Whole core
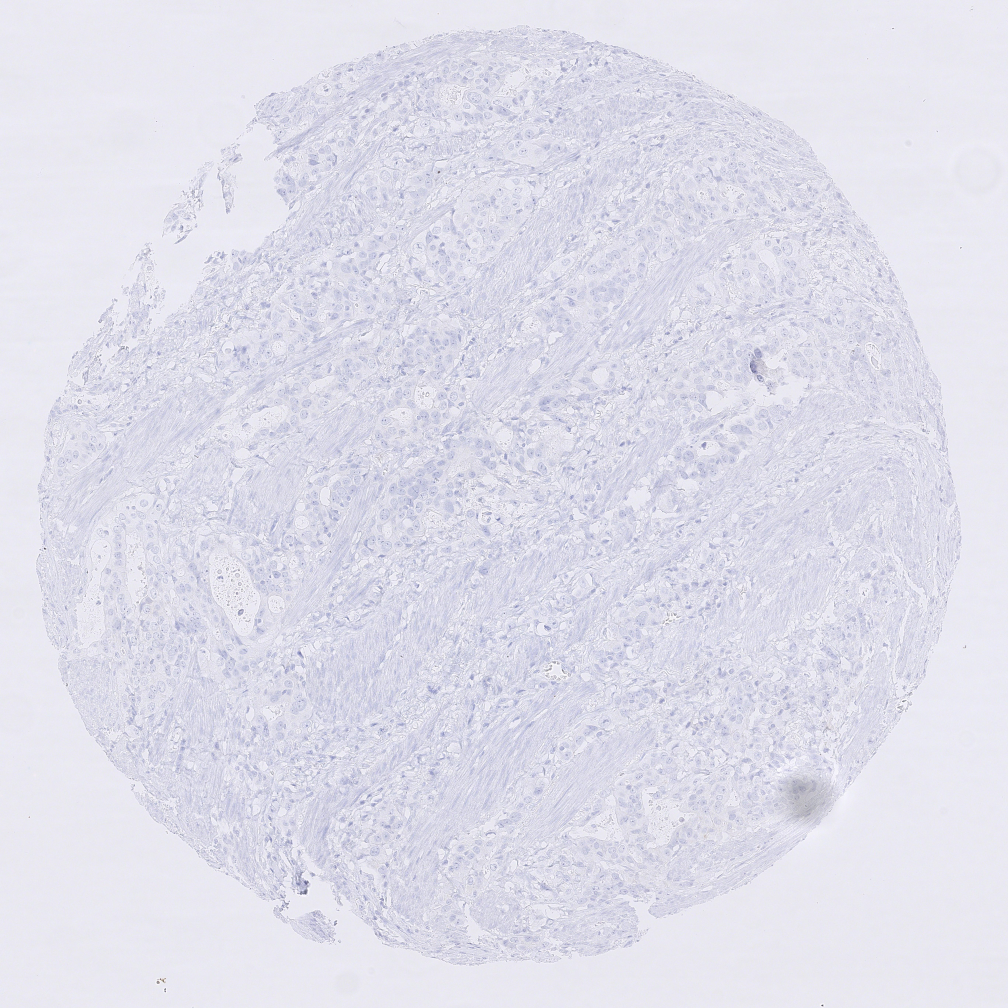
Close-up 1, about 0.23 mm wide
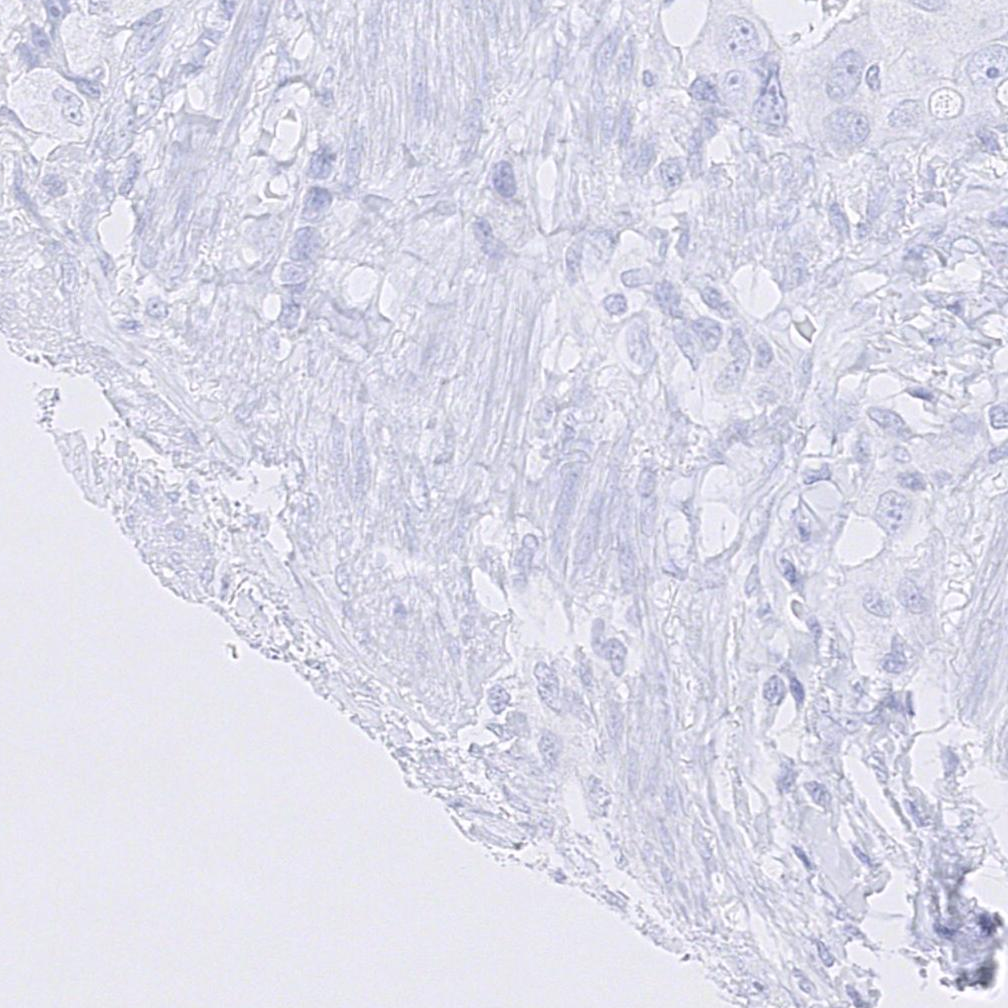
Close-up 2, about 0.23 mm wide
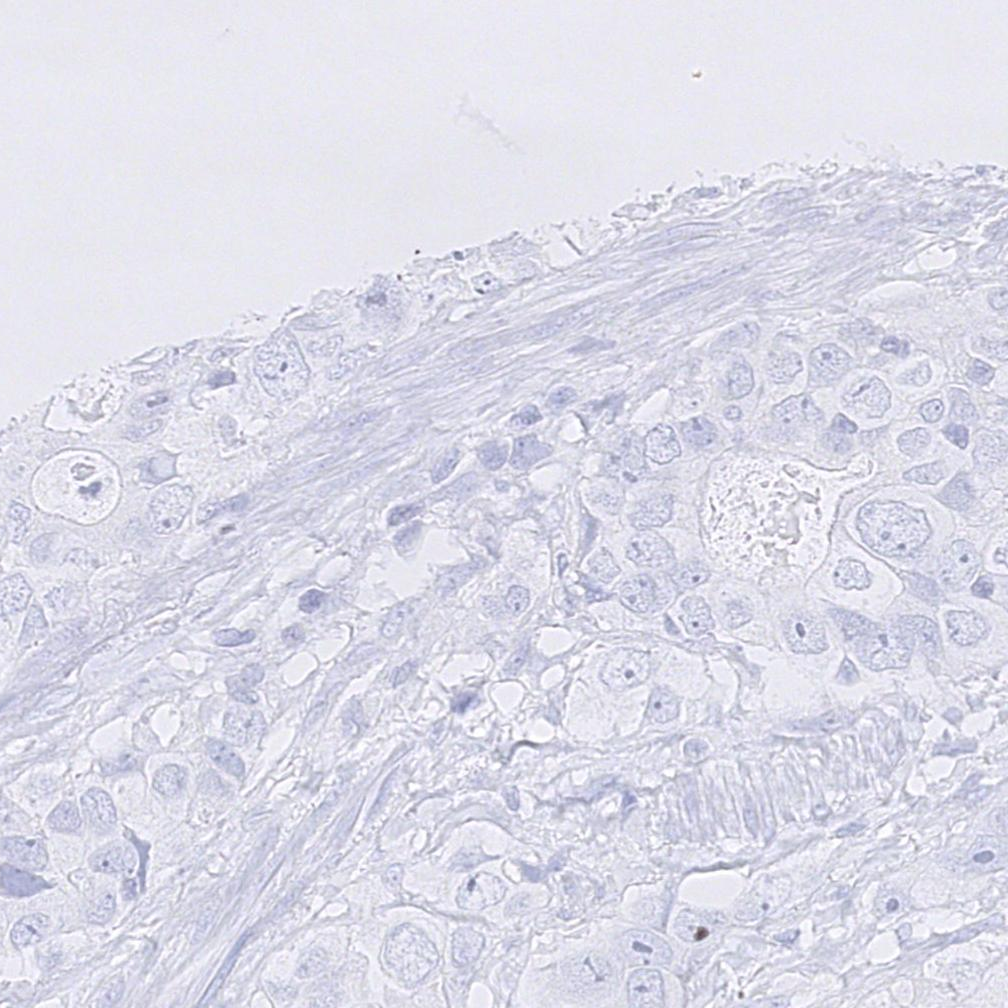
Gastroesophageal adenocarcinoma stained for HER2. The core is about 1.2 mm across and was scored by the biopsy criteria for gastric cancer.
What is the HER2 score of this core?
HER2 IHC score: 0 (negative).